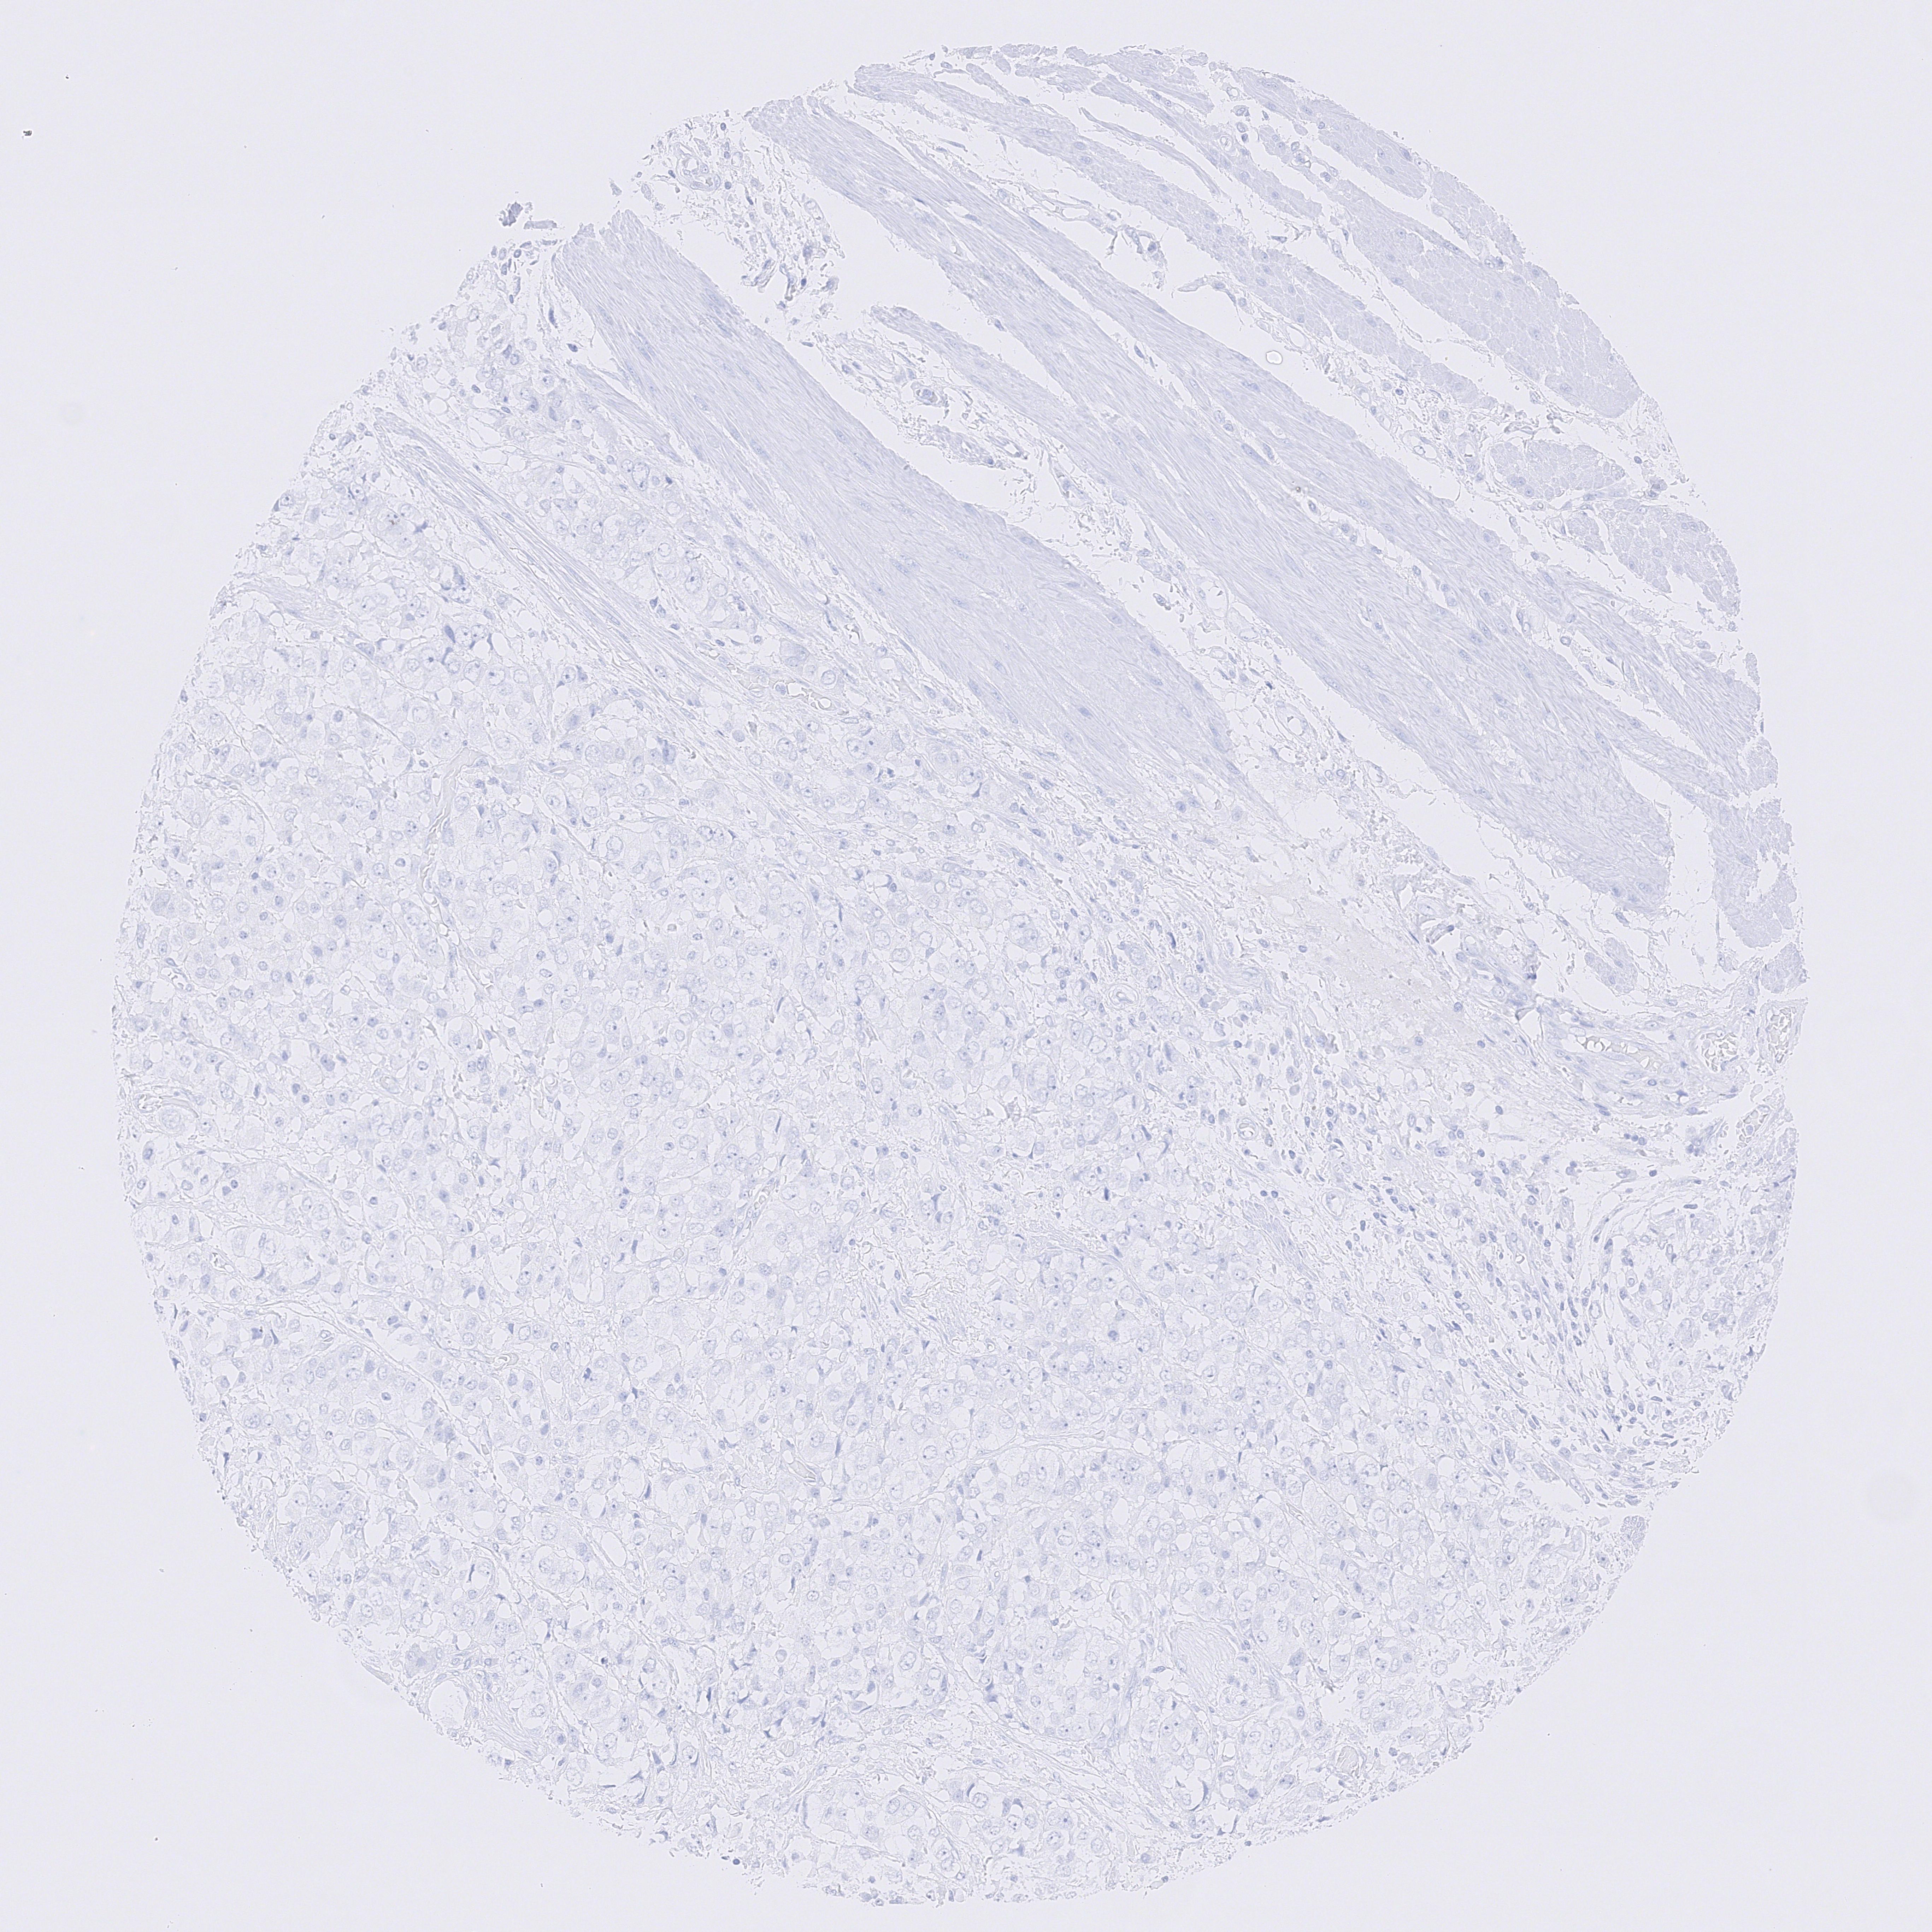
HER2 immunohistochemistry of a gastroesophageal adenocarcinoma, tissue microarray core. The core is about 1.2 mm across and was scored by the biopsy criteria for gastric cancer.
{"her2_ihc_score": "0", "interpretation": "negative"}